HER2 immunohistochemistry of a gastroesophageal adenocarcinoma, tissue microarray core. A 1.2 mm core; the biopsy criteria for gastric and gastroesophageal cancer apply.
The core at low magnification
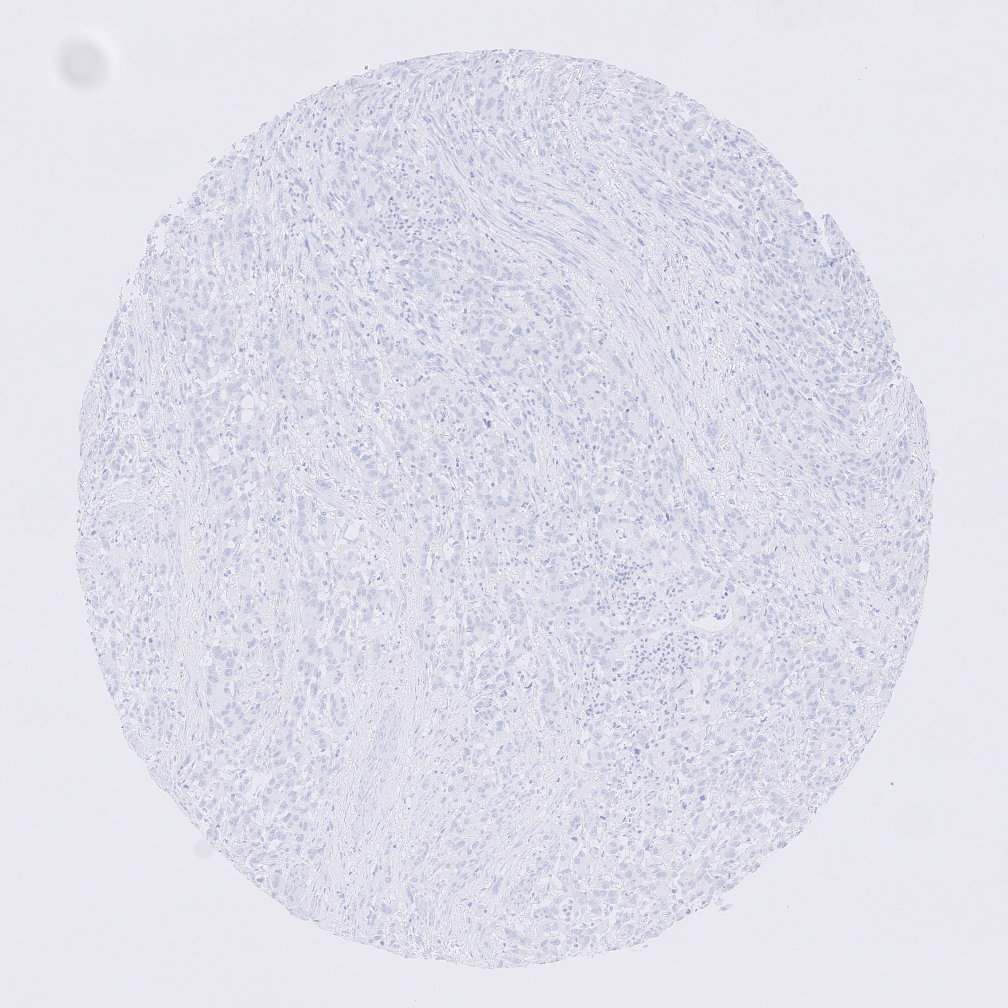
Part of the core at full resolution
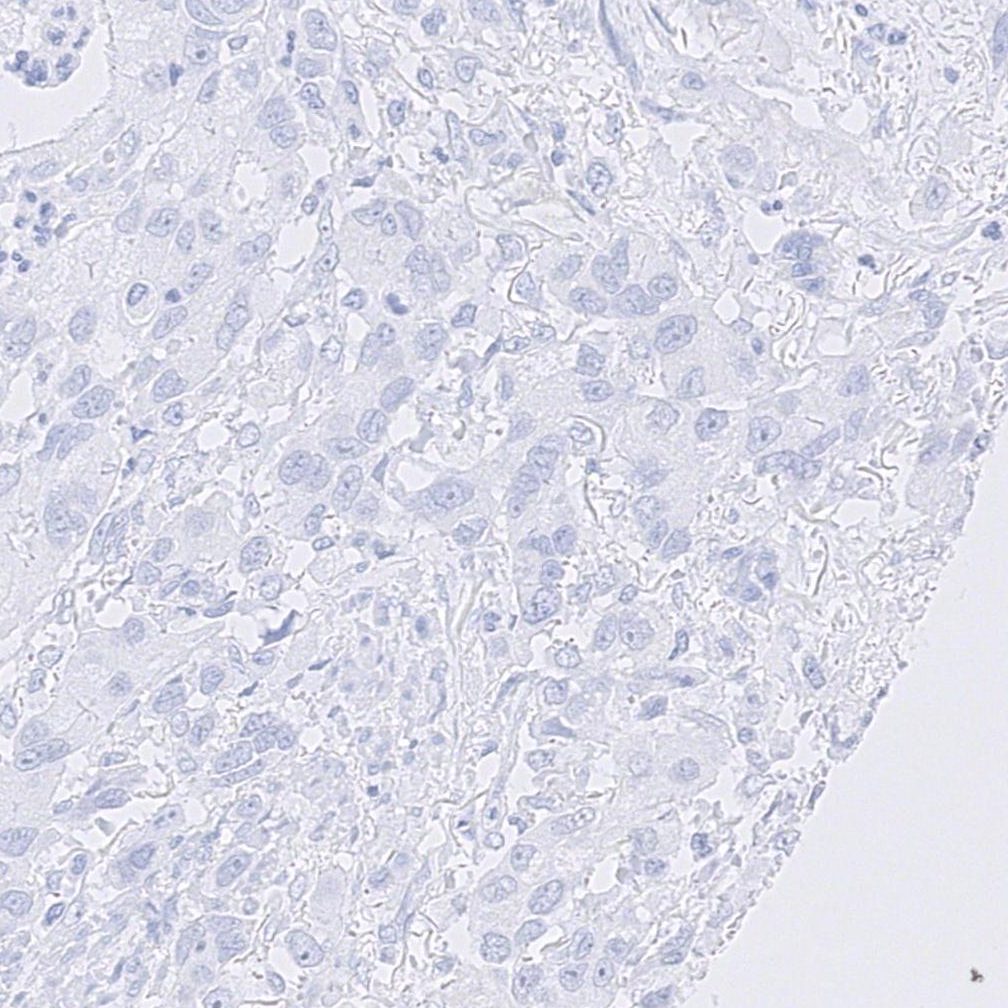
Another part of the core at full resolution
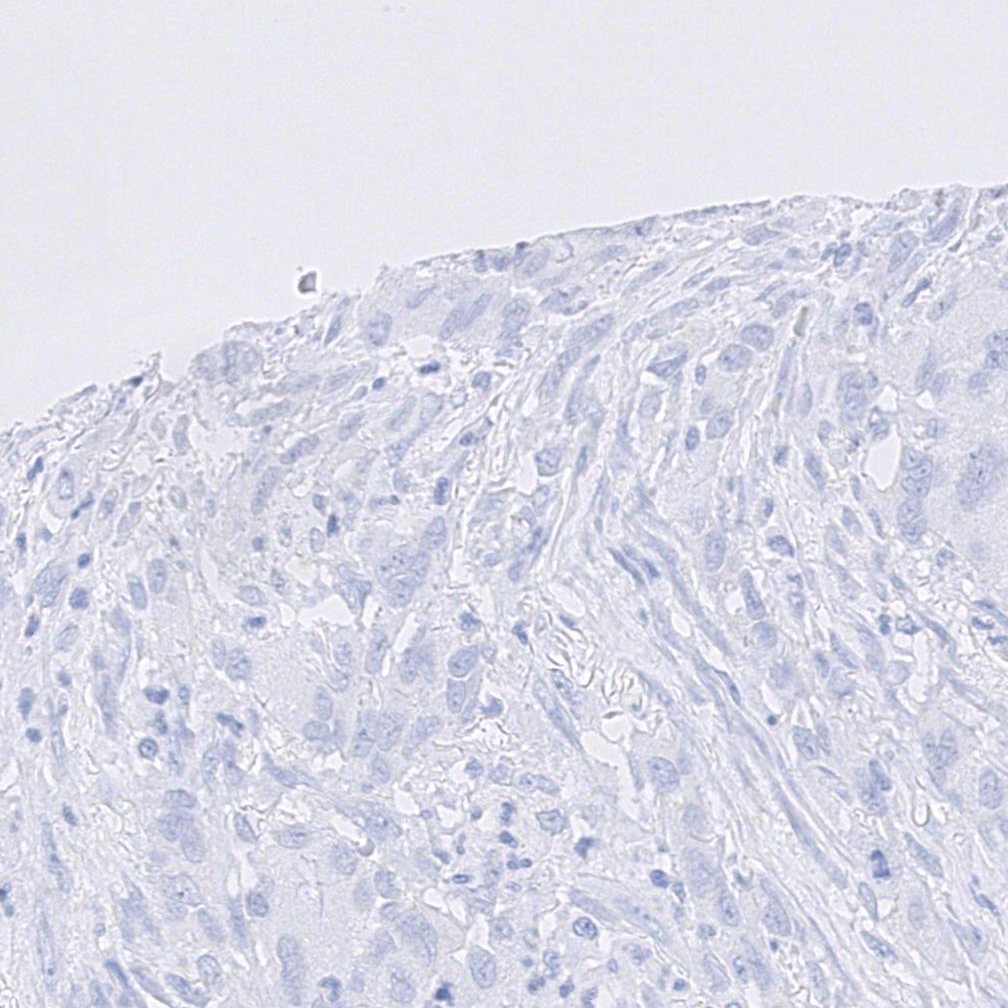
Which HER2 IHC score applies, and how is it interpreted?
HER2 IHC score 0, negative.